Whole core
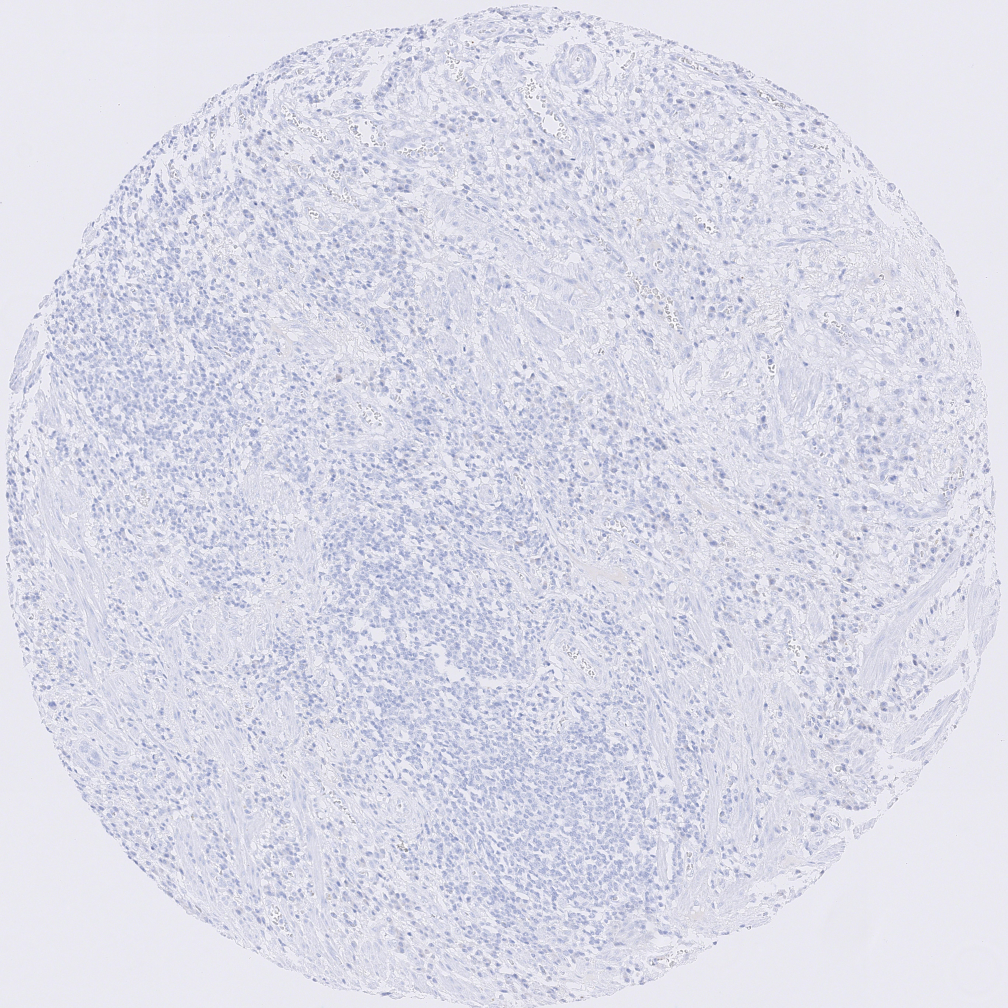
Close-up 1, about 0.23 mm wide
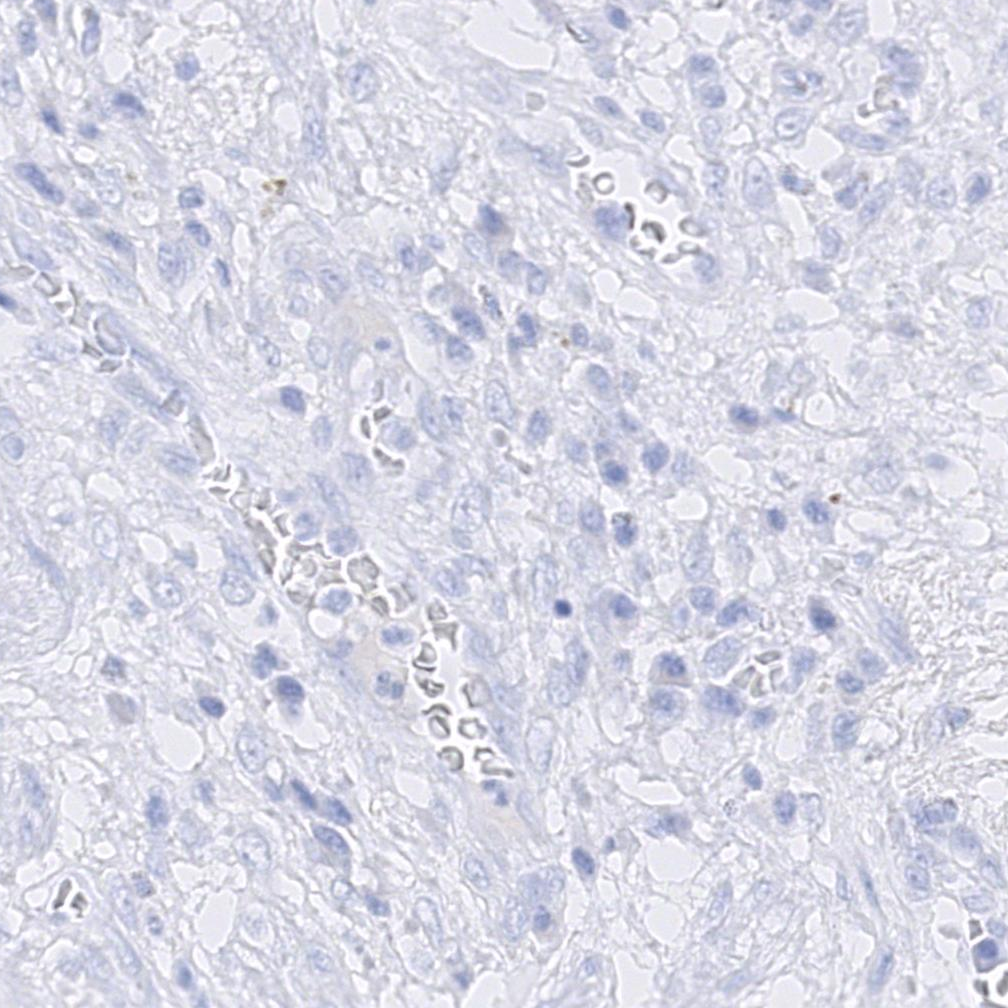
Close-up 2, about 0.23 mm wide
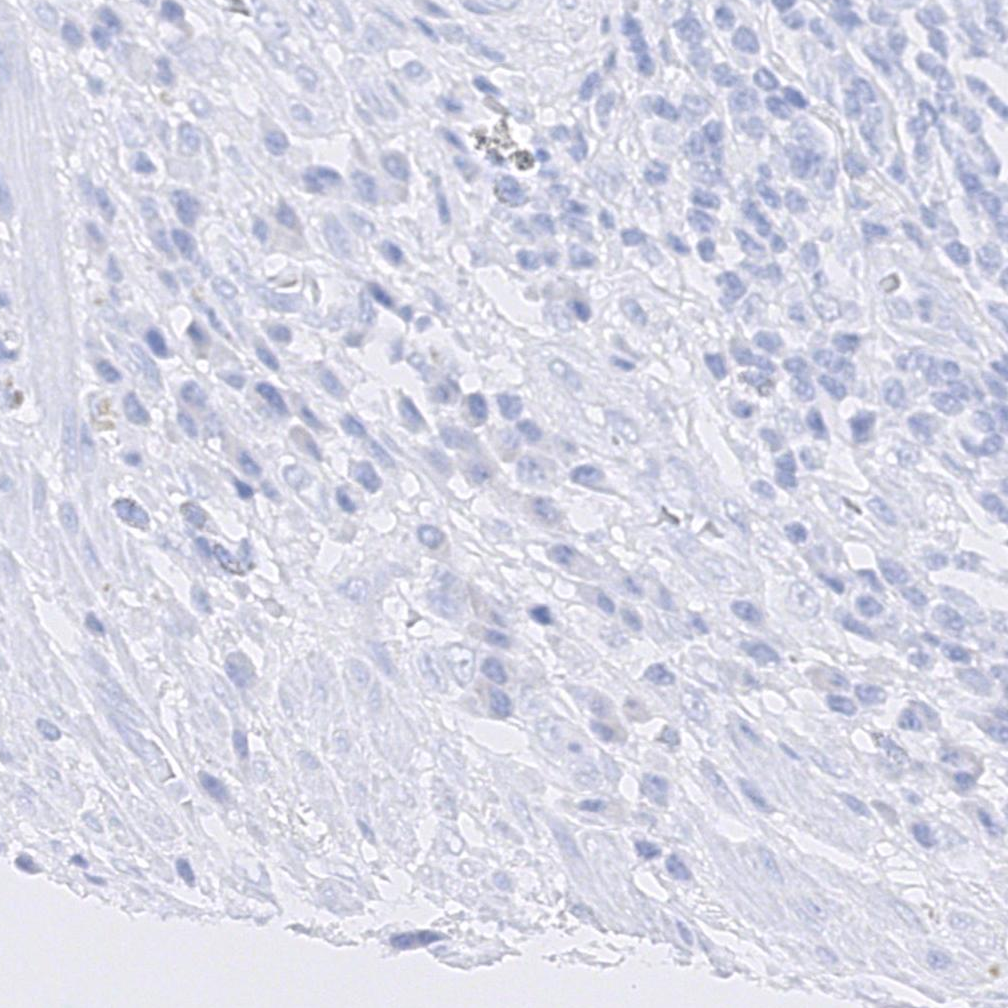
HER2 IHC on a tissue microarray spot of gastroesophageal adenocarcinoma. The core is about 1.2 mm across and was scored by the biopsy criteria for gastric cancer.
HER2 score: 0 (negative).